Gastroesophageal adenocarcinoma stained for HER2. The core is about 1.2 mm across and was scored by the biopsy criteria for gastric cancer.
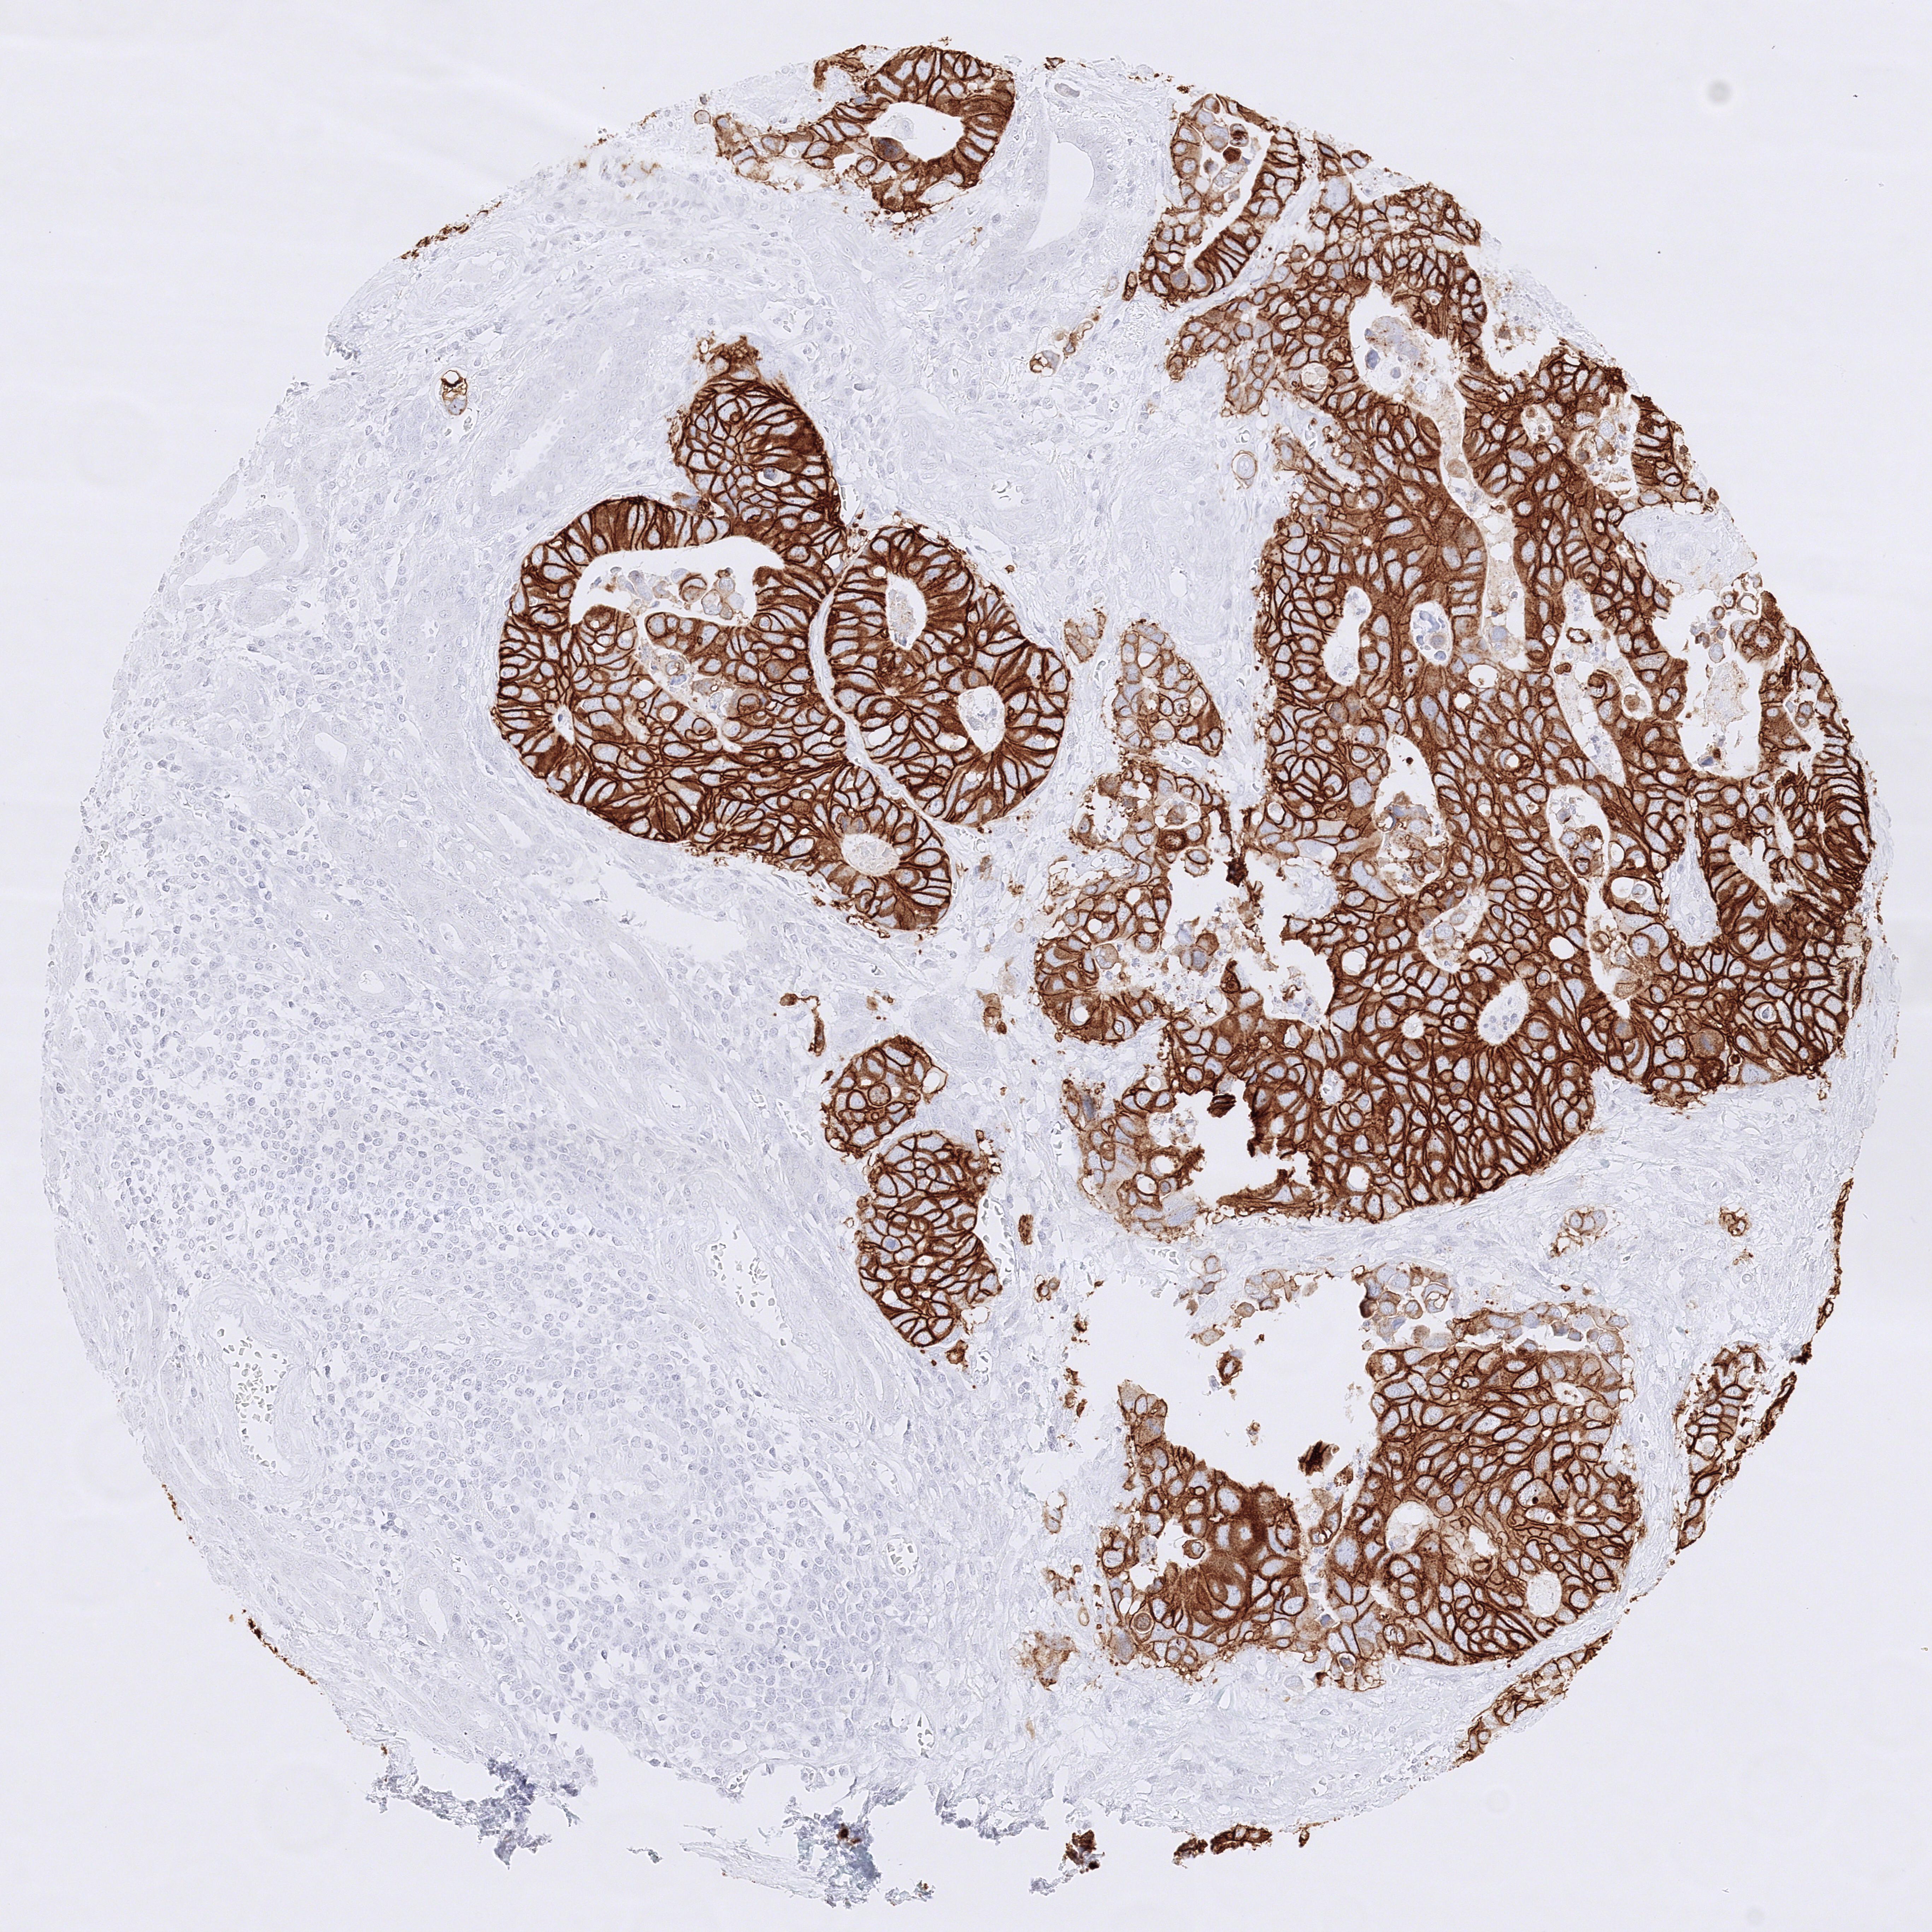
HER2 score: 3+
Interpretation: positive